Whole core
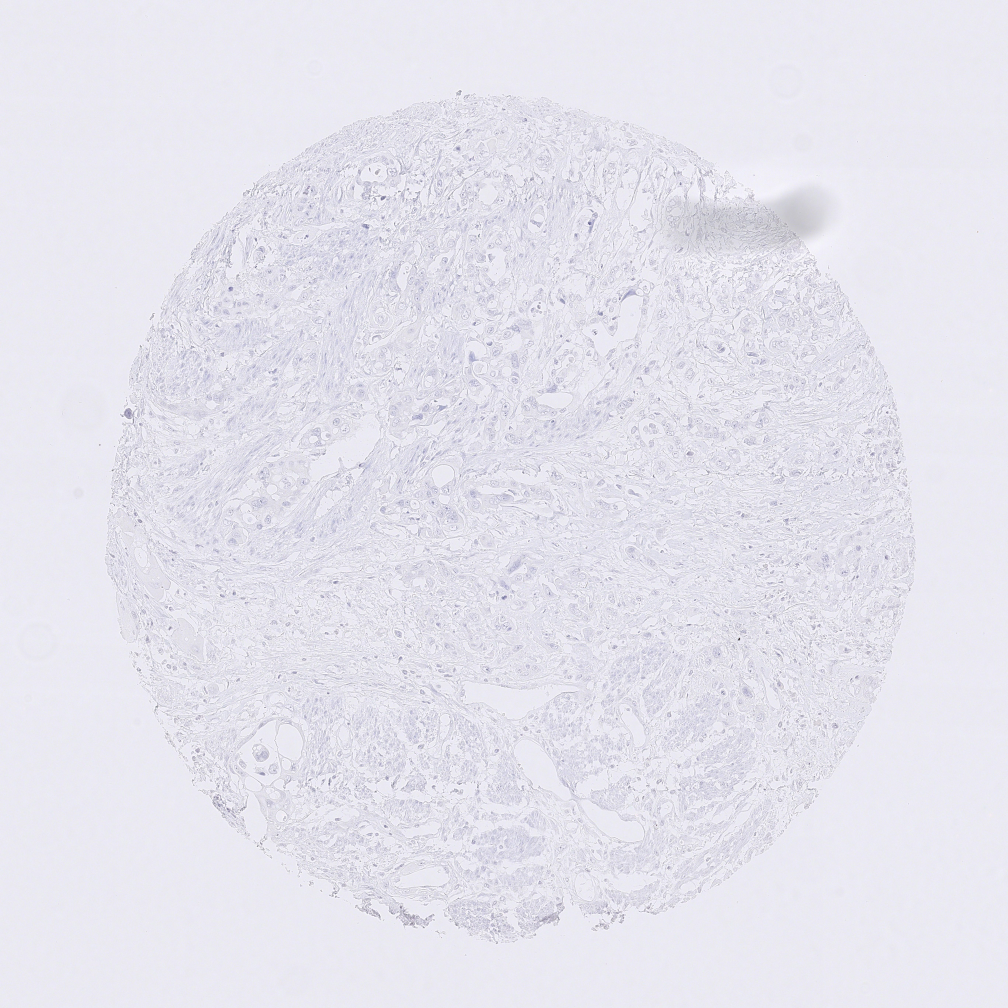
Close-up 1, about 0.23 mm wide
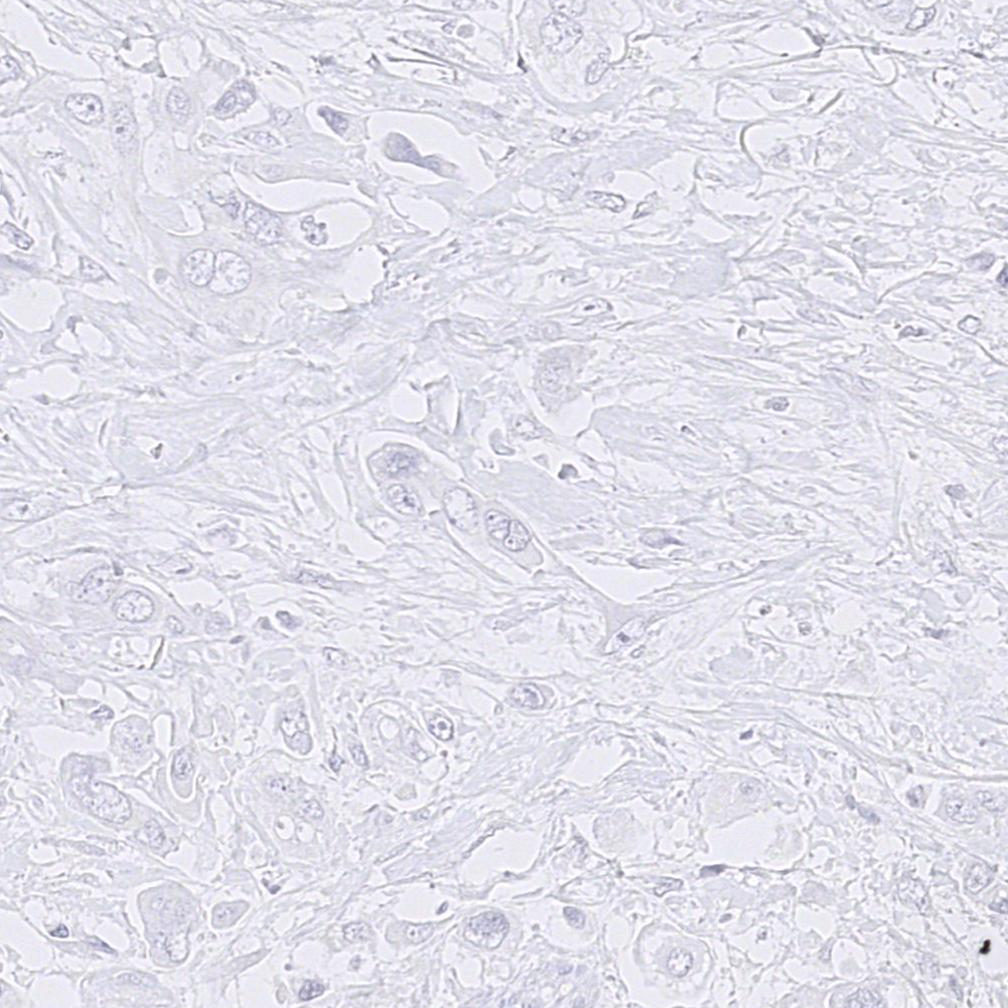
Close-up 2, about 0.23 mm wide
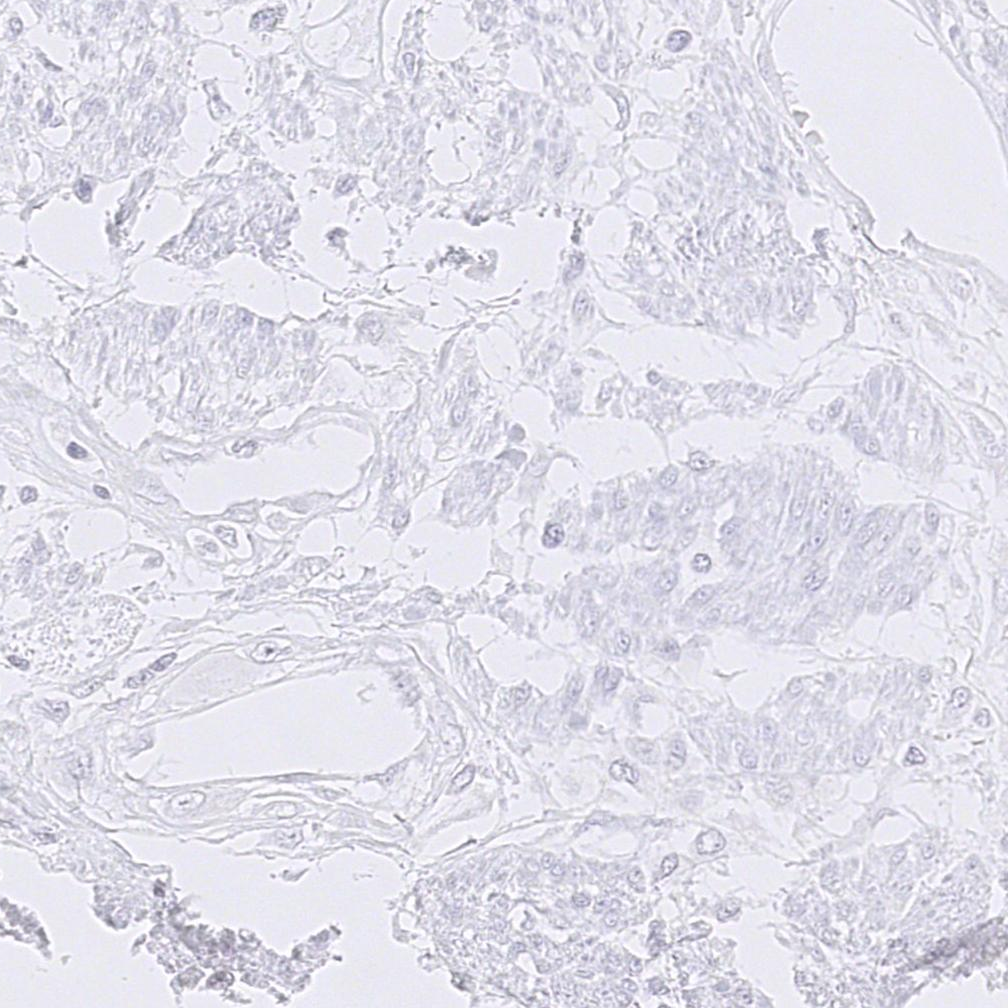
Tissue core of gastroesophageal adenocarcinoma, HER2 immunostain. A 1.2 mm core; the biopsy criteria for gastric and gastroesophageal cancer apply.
IHC score: 0
Interpretation: negative